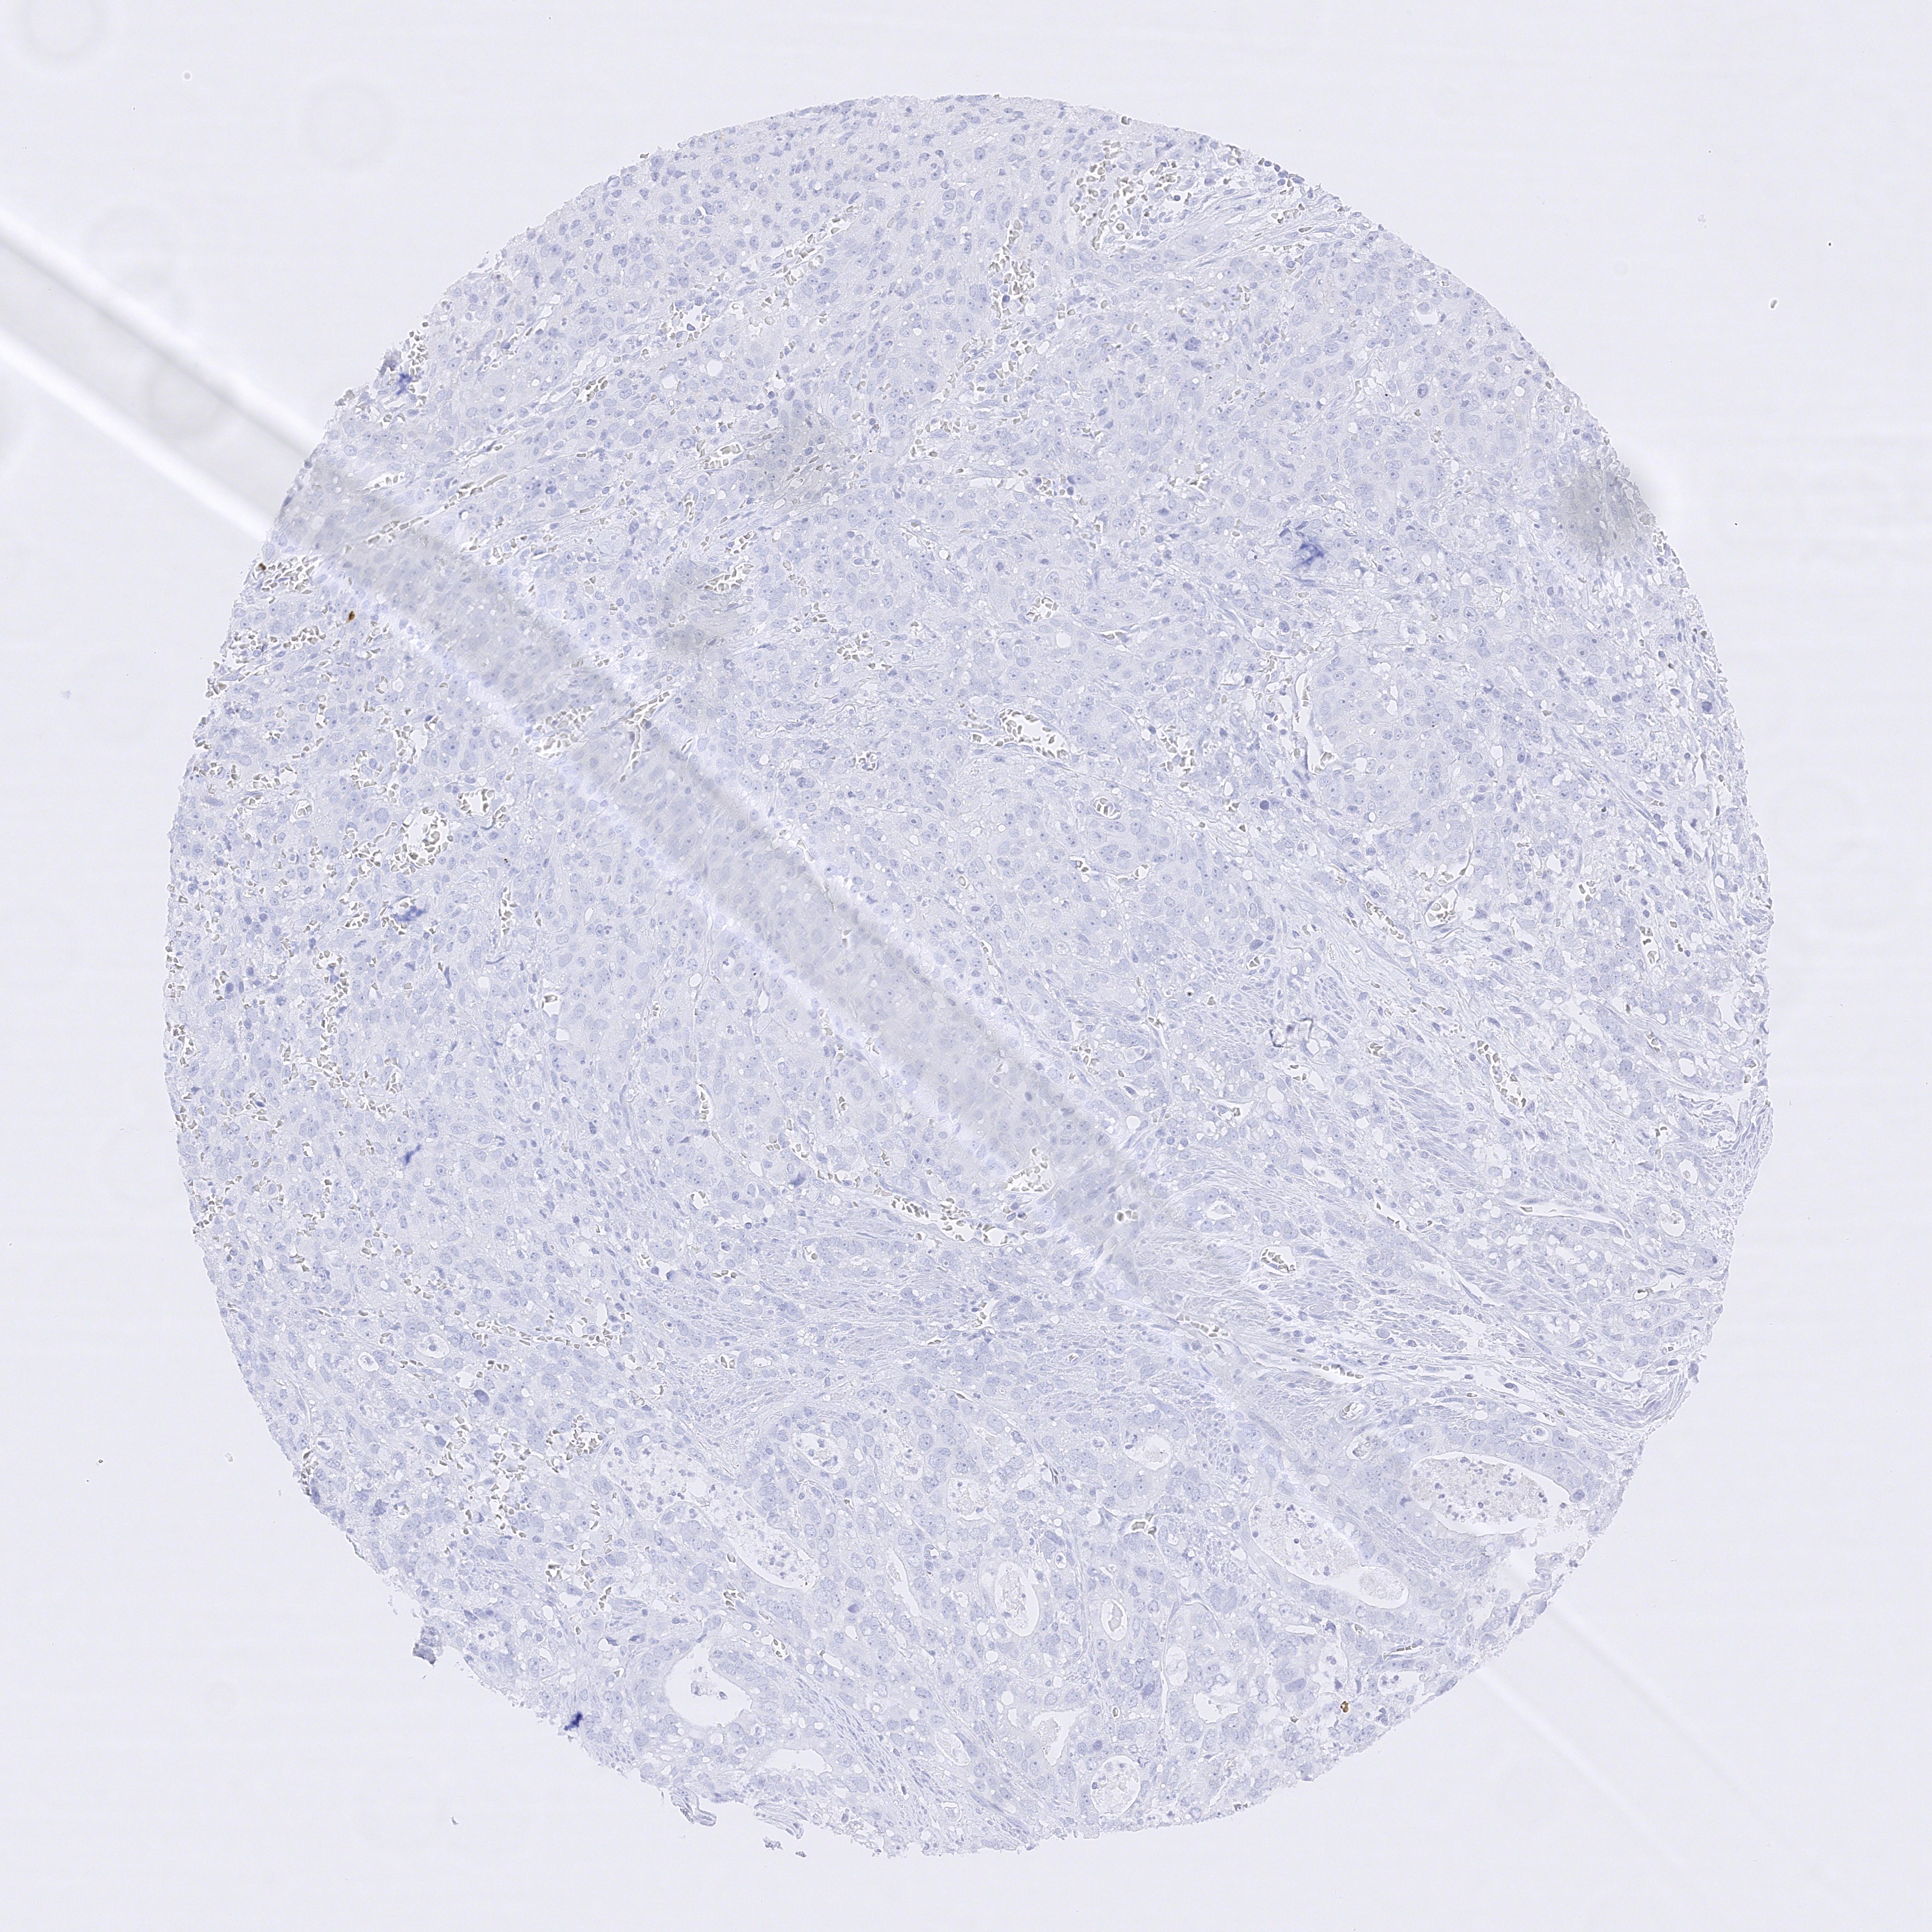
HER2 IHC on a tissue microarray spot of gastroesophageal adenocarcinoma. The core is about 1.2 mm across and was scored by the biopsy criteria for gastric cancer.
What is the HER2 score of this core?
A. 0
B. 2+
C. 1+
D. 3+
A. 0